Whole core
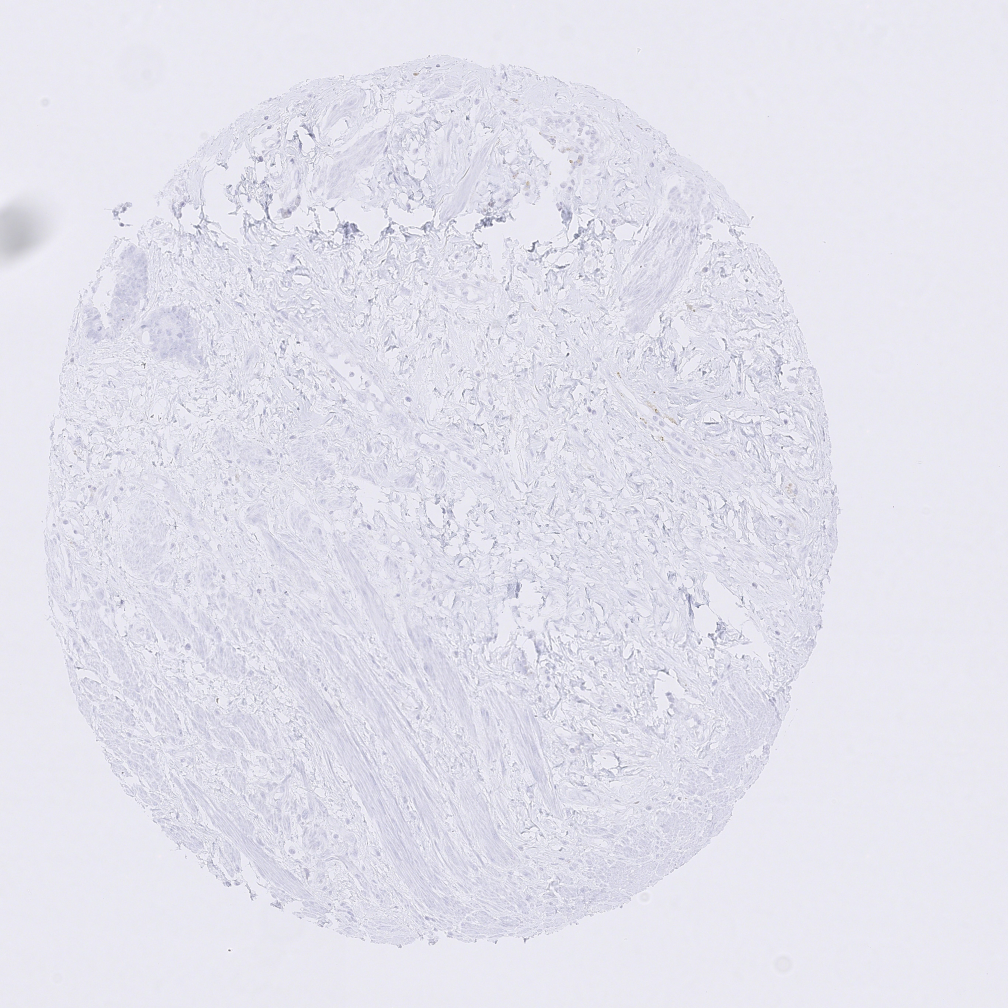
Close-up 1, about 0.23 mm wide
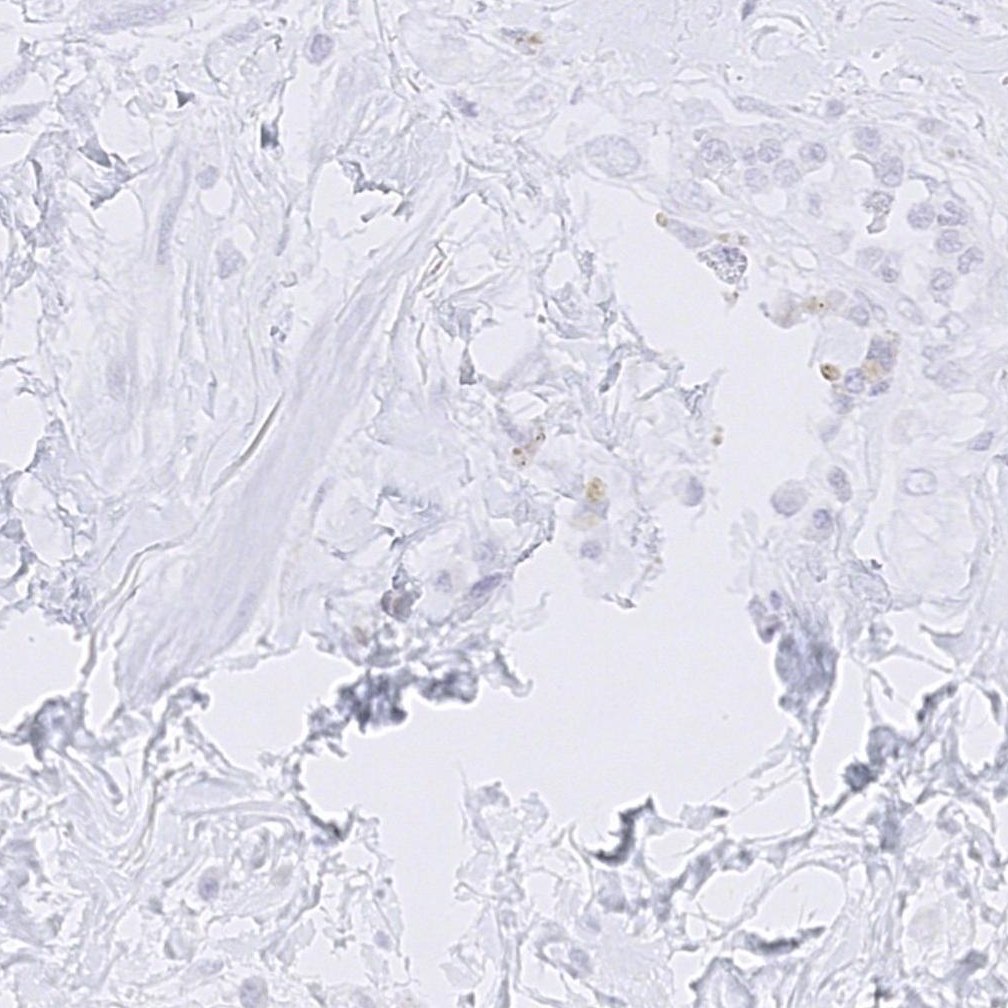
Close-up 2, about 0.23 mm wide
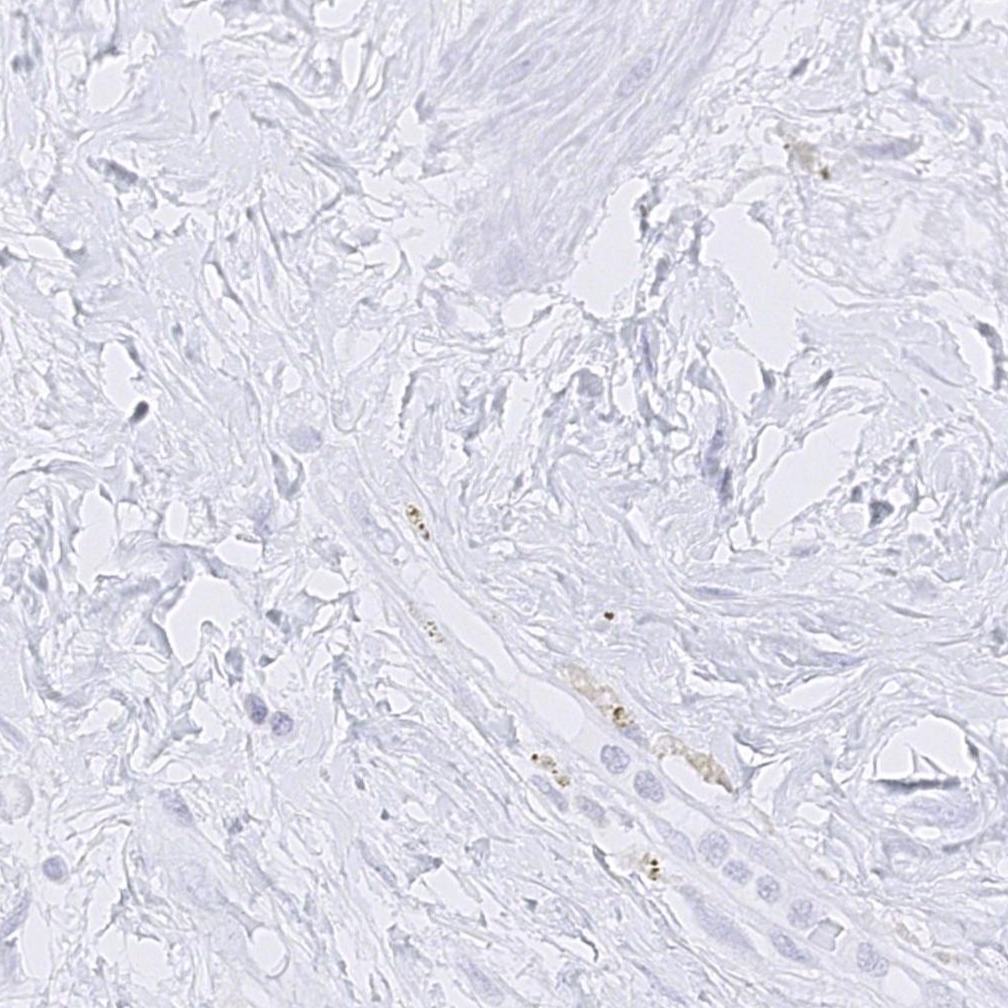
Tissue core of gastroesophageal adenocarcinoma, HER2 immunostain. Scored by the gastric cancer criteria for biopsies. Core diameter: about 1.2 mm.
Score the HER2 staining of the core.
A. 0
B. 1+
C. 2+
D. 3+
A. 0